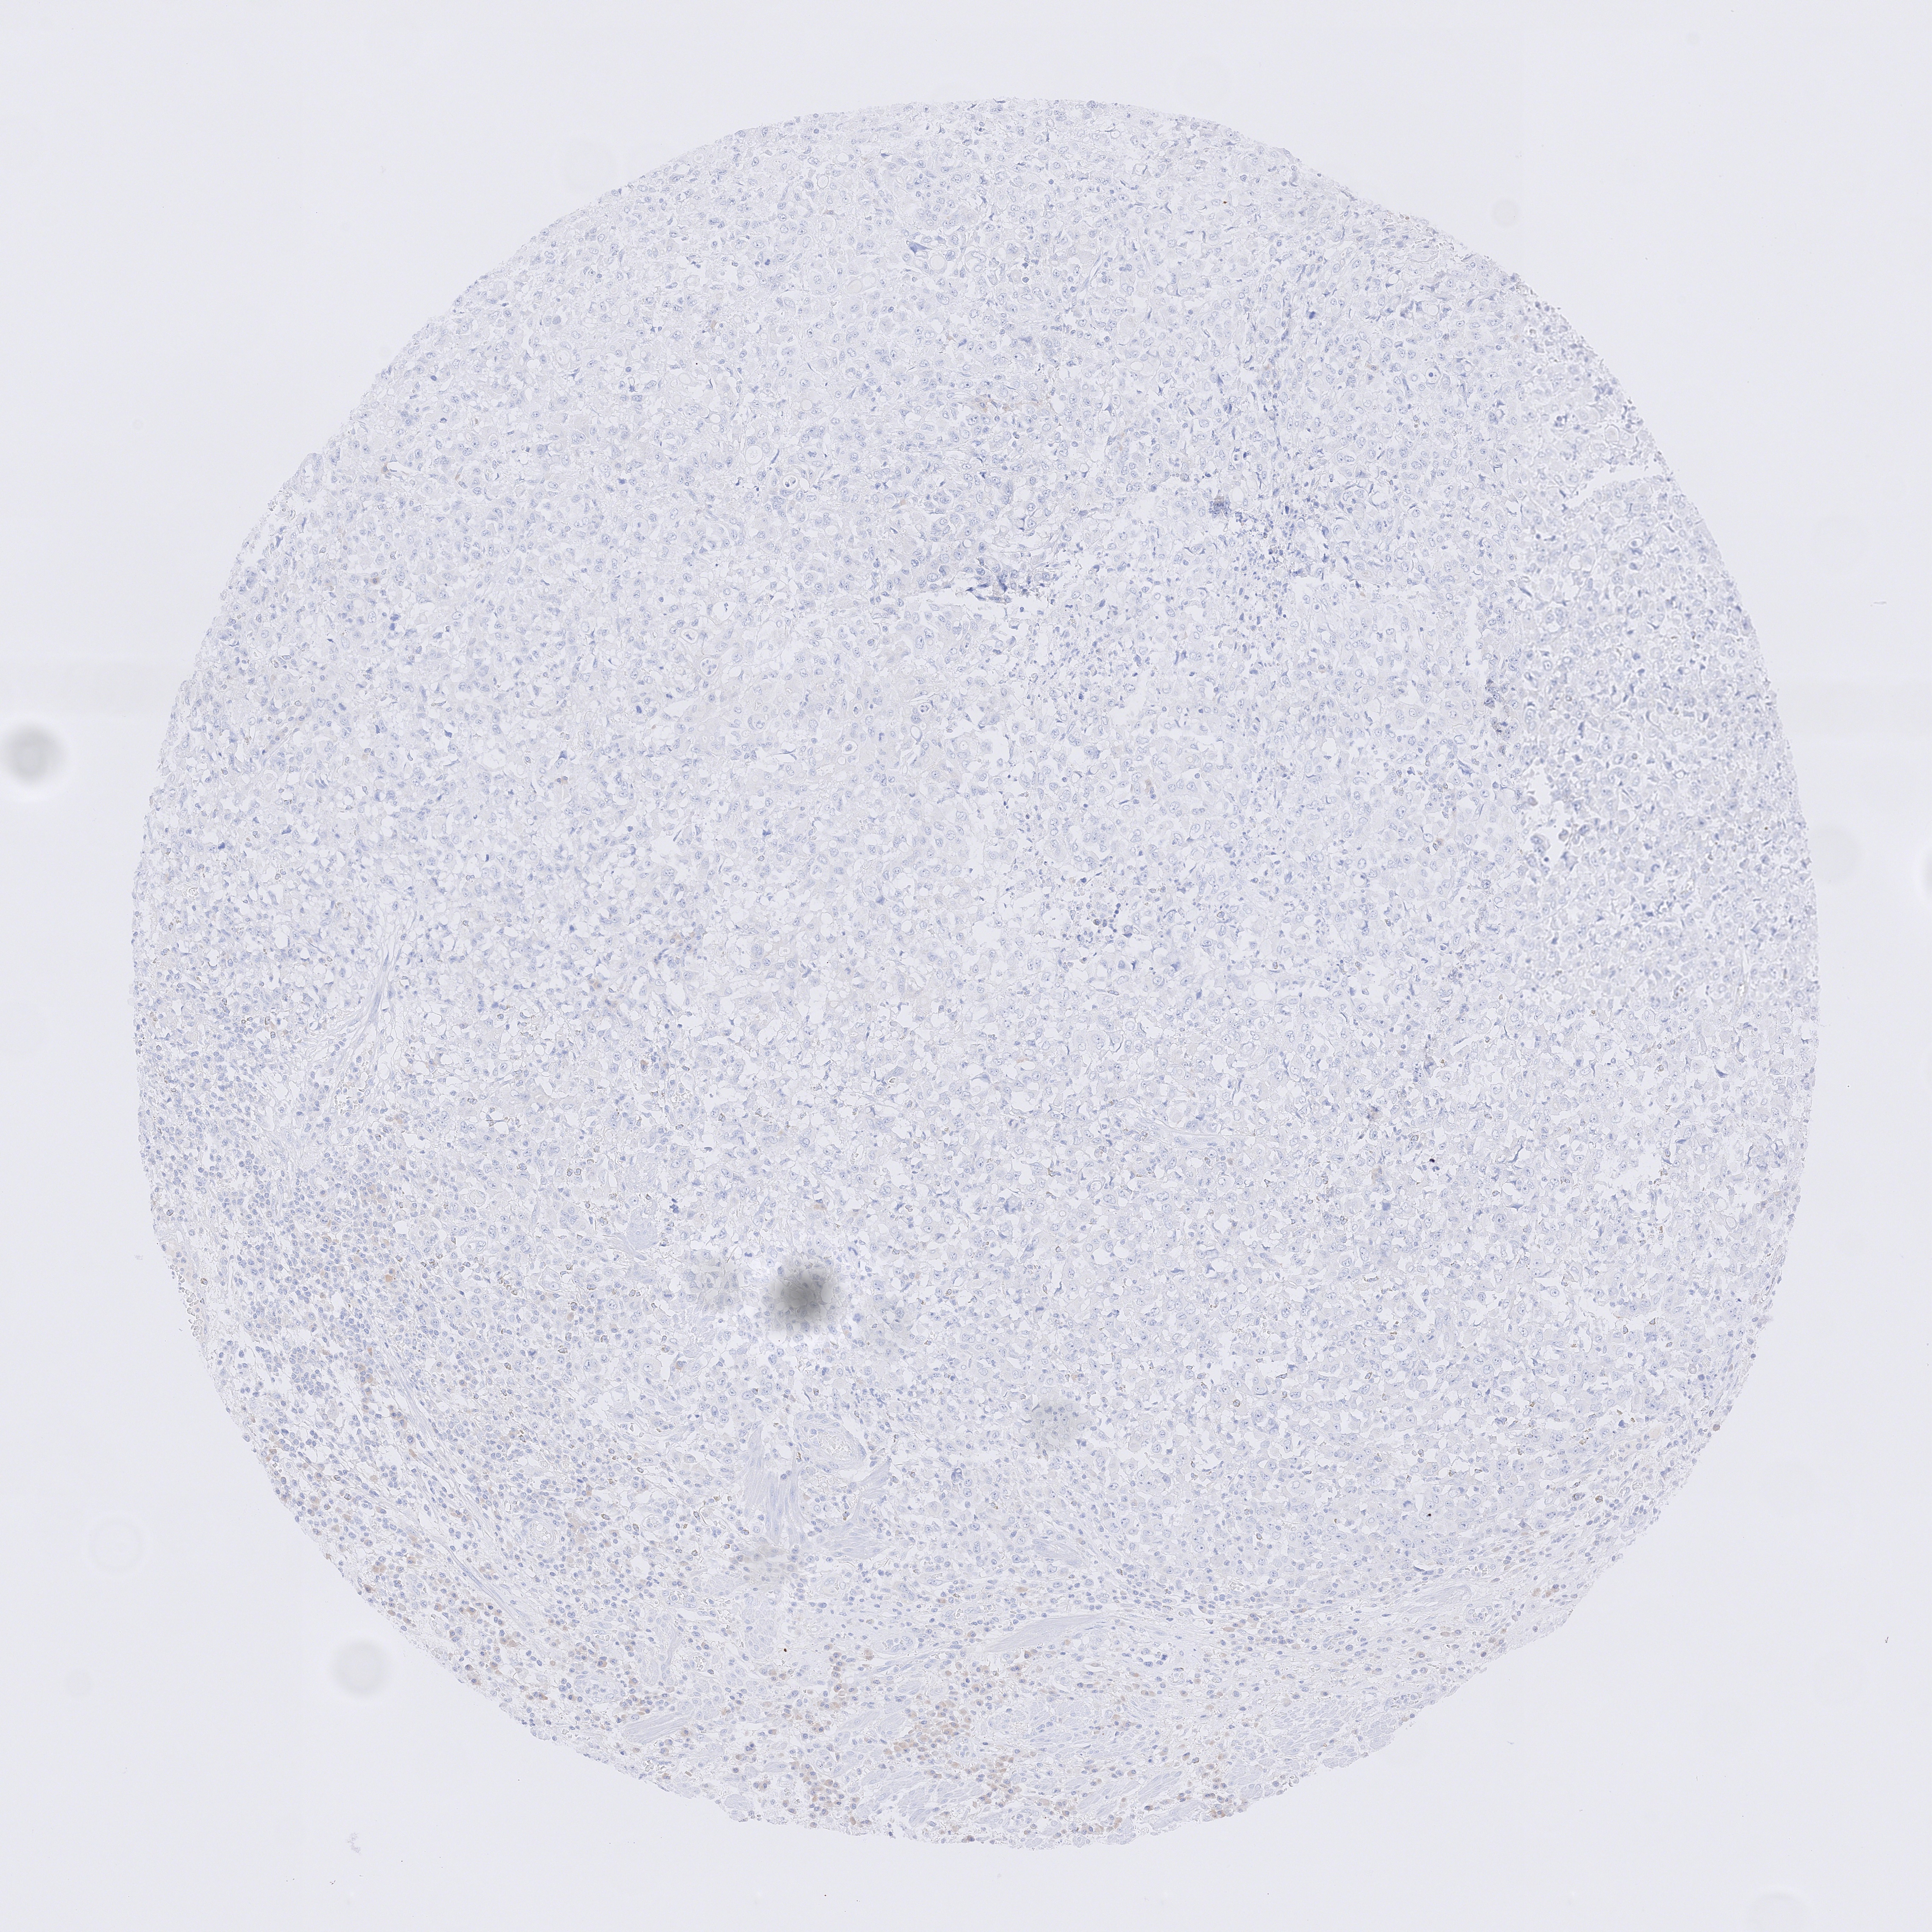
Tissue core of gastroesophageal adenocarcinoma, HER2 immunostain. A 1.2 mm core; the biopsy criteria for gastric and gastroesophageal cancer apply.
This core's HER2 status is negative.